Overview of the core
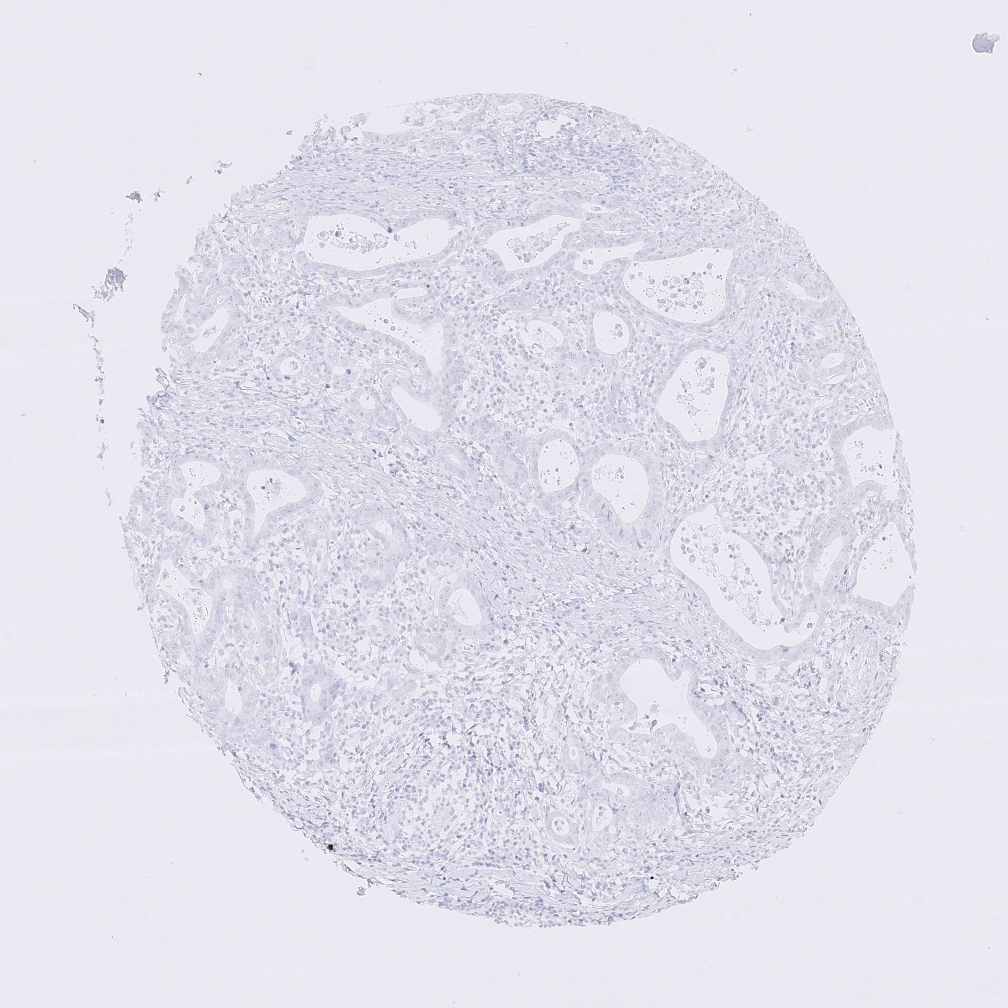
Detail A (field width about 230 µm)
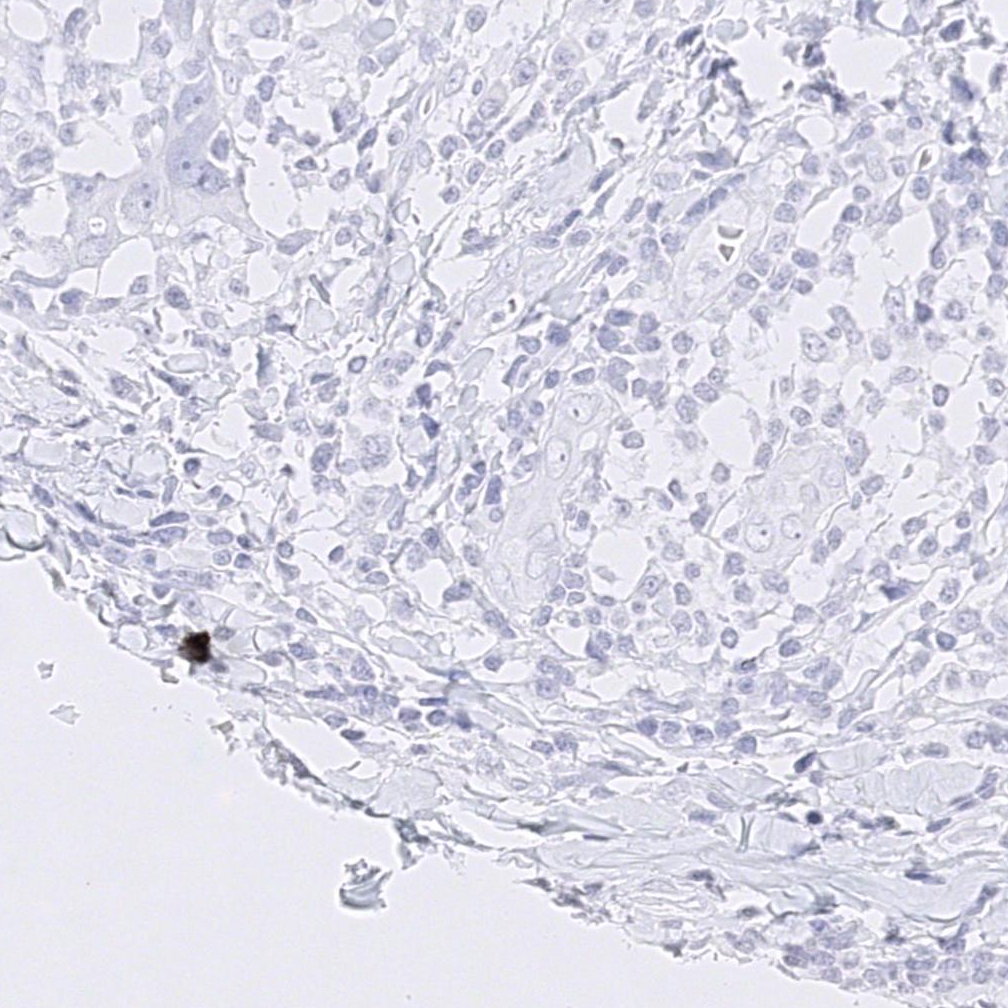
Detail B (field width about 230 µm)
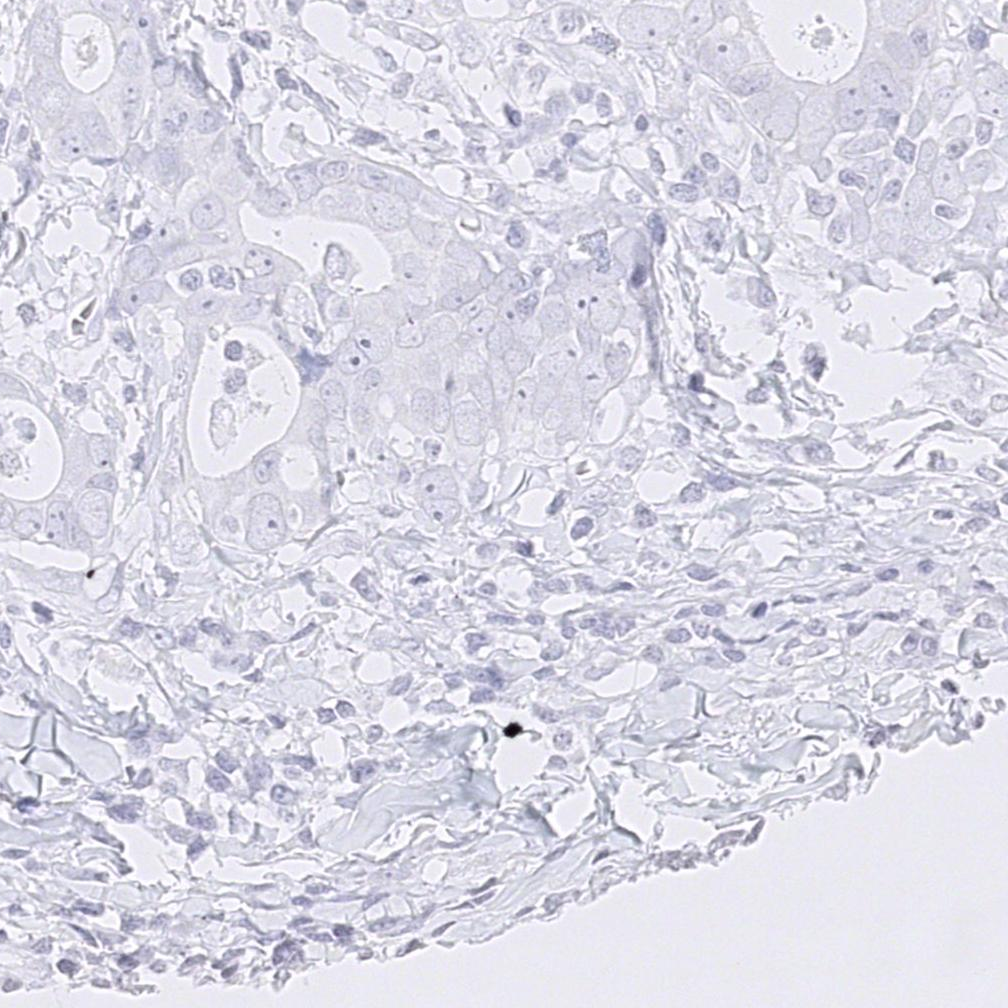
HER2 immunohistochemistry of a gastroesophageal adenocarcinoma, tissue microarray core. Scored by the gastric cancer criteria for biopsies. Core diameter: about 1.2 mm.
HER2 score: 0
Interpretation: negative